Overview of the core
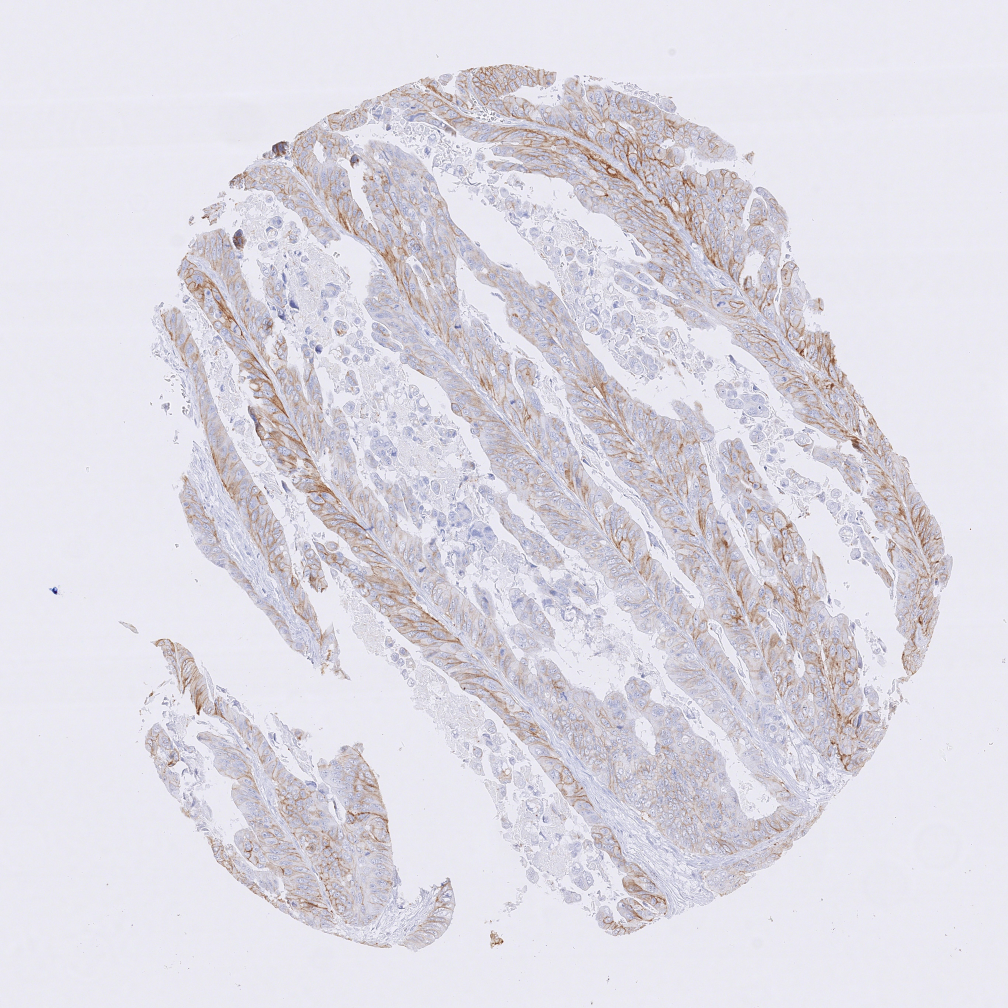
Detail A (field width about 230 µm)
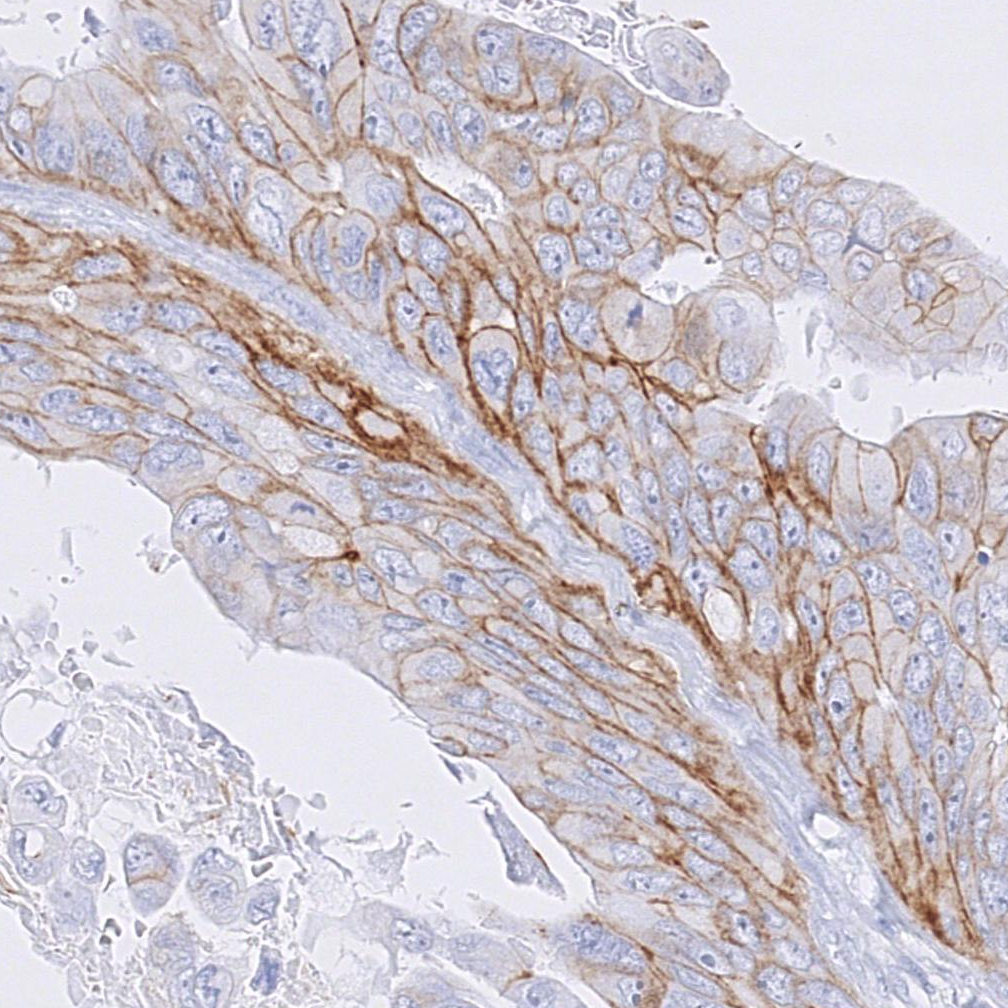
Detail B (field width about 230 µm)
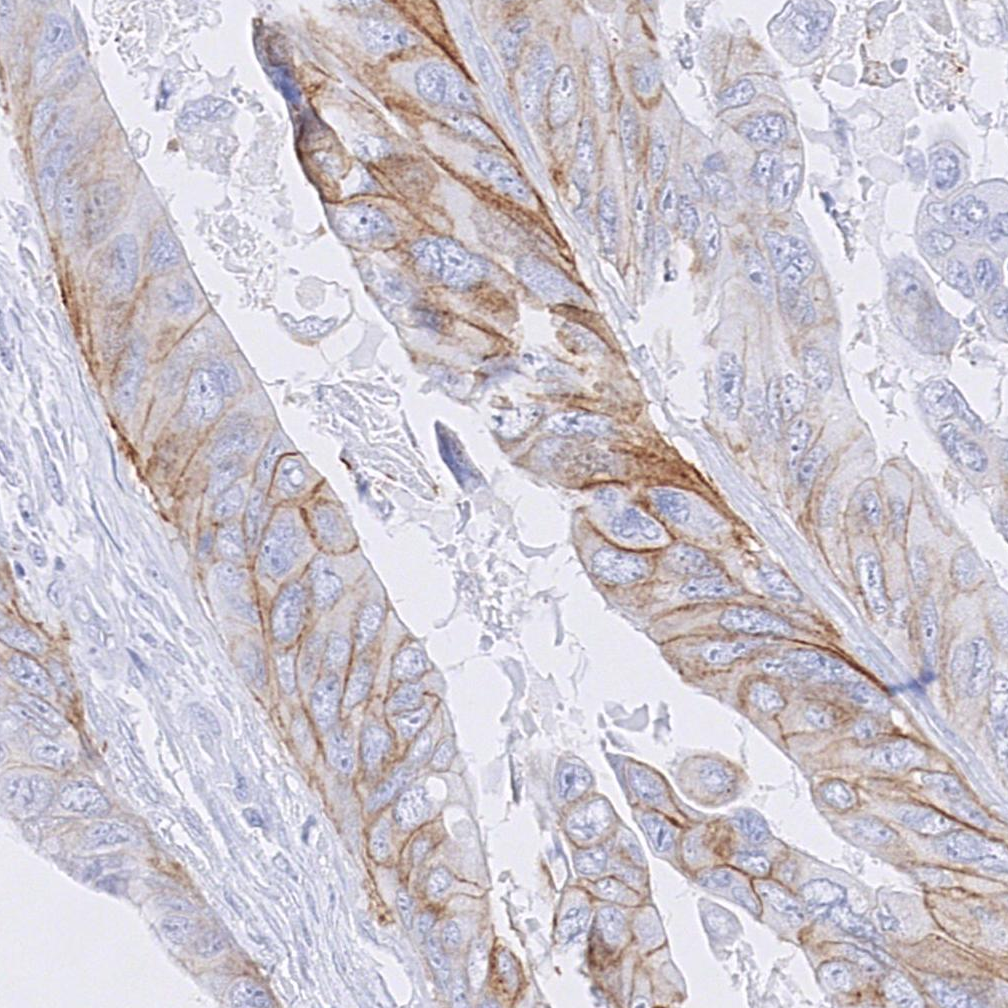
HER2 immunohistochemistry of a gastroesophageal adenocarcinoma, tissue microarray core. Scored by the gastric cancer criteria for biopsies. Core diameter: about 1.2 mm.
{"her2_ihc_score": "2+", "interpretation": "equivocal"}
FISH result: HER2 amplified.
The final HER2 status is positive.